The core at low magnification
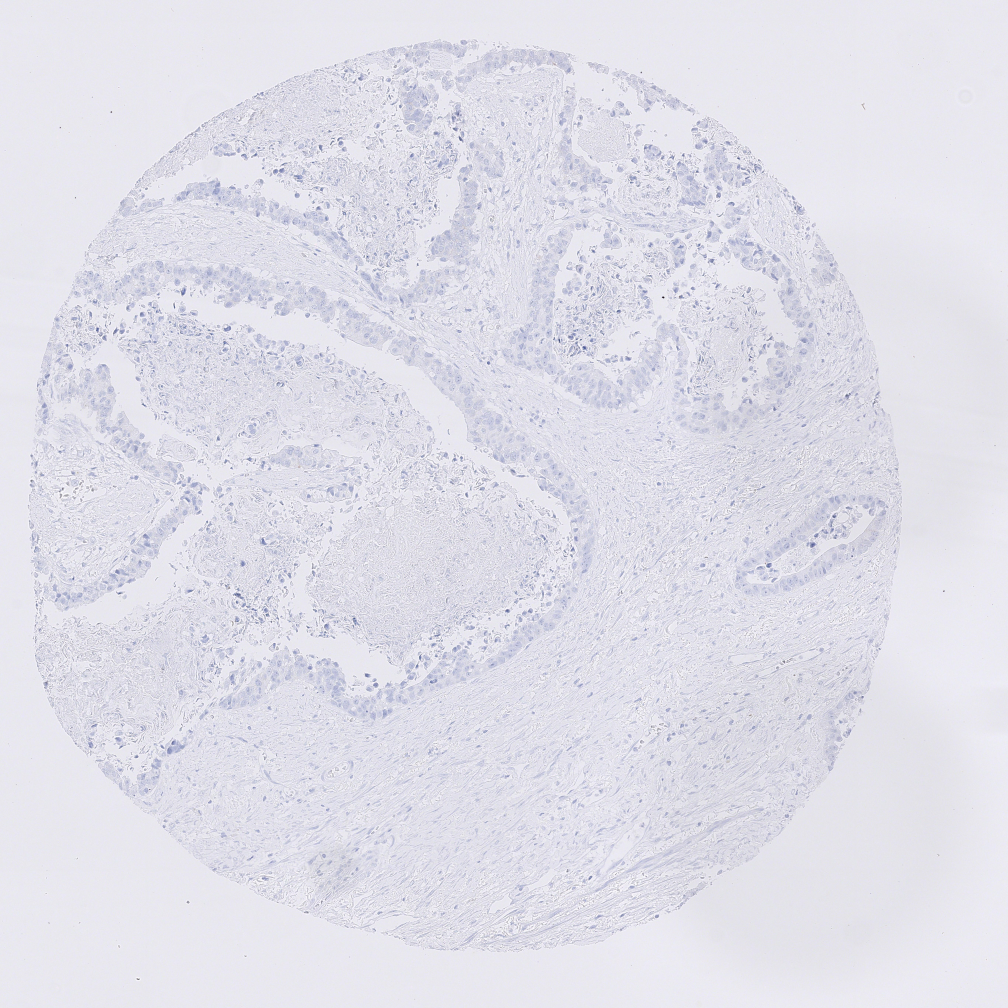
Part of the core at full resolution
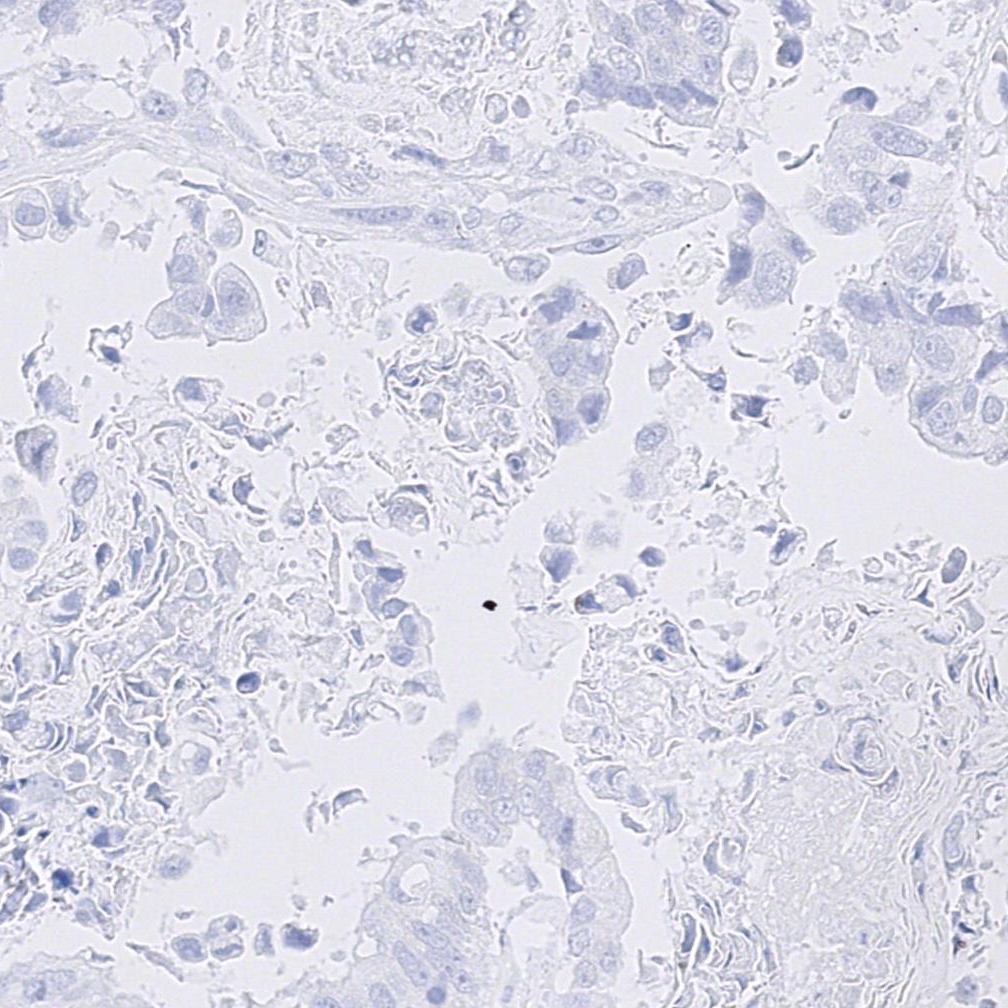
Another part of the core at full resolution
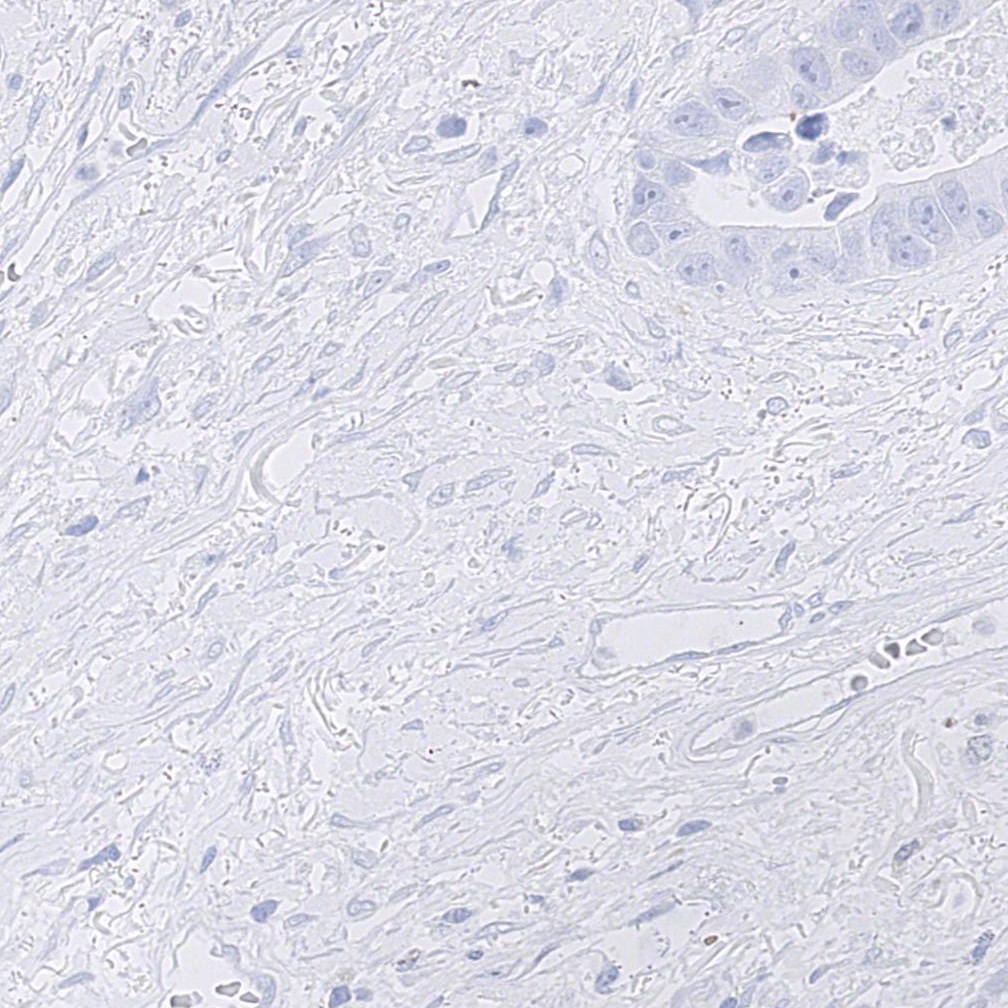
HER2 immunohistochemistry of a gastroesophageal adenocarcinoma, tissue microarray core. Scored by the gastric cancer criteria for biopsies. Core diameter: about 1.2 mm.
{"her2_score": "0", "interpretation": "negative"}